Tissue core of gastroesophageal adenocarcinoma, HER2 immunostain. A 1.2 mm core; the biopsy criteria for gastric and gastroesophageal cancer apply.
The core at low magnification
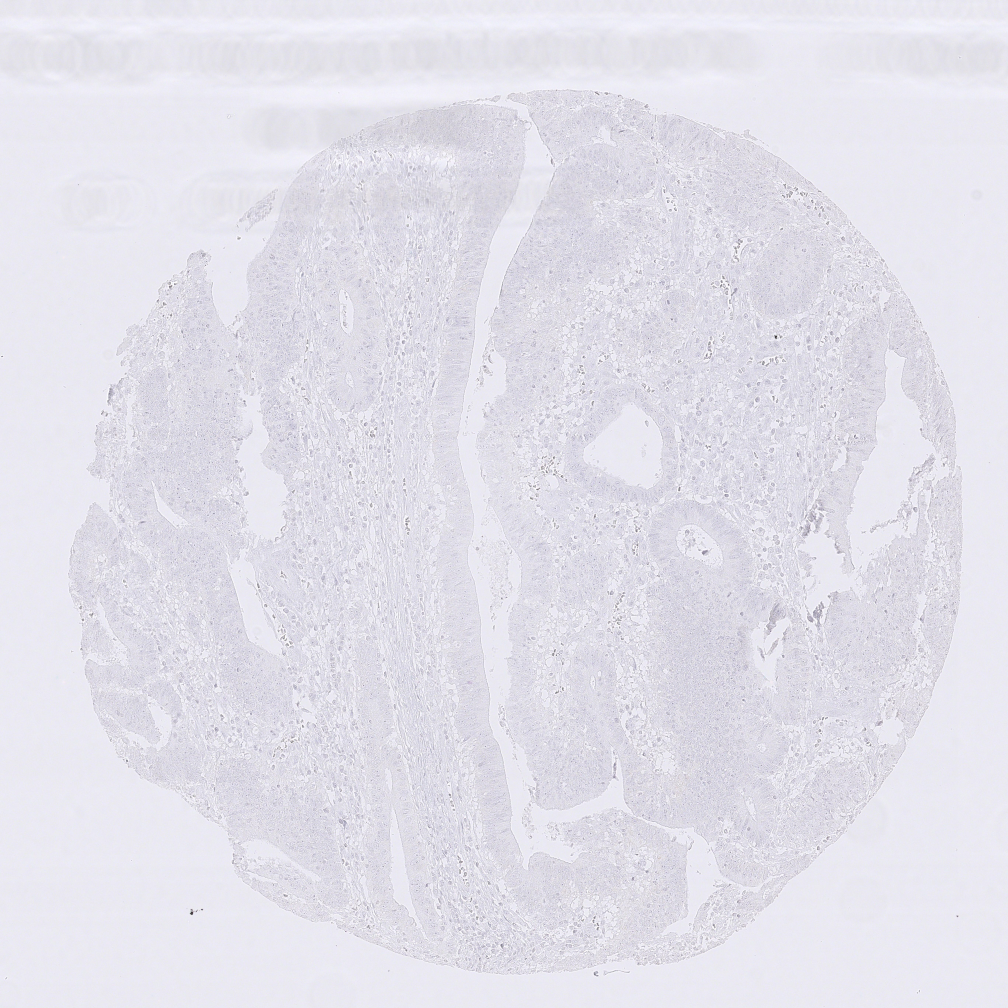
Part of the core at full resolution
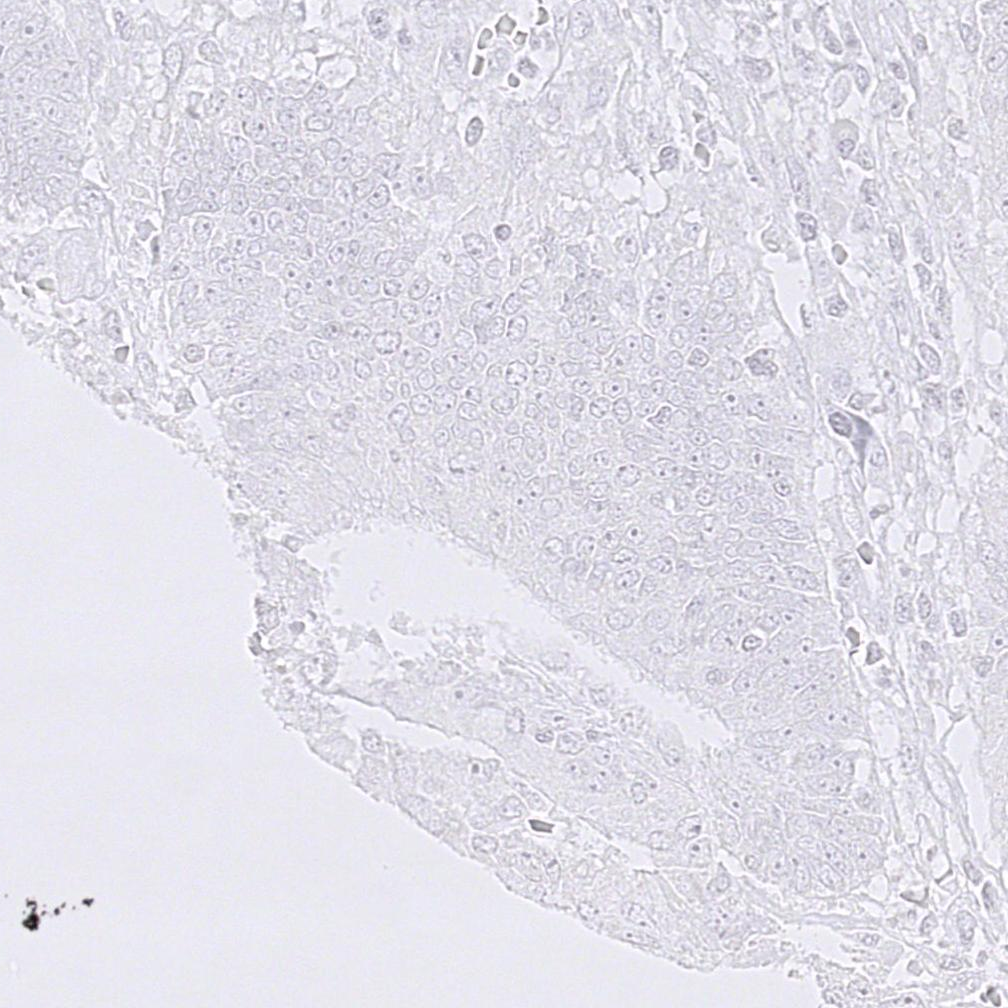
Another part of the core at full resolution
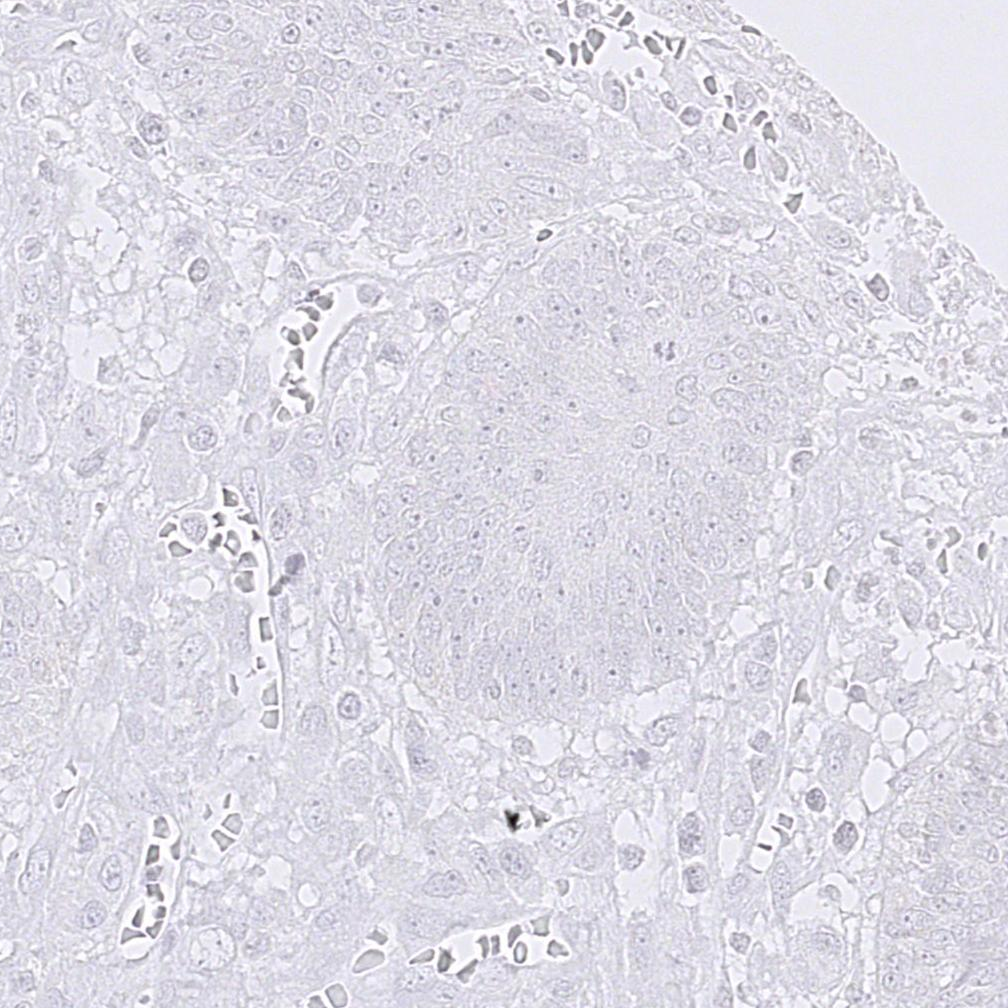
HER2 score: 0 (negative).